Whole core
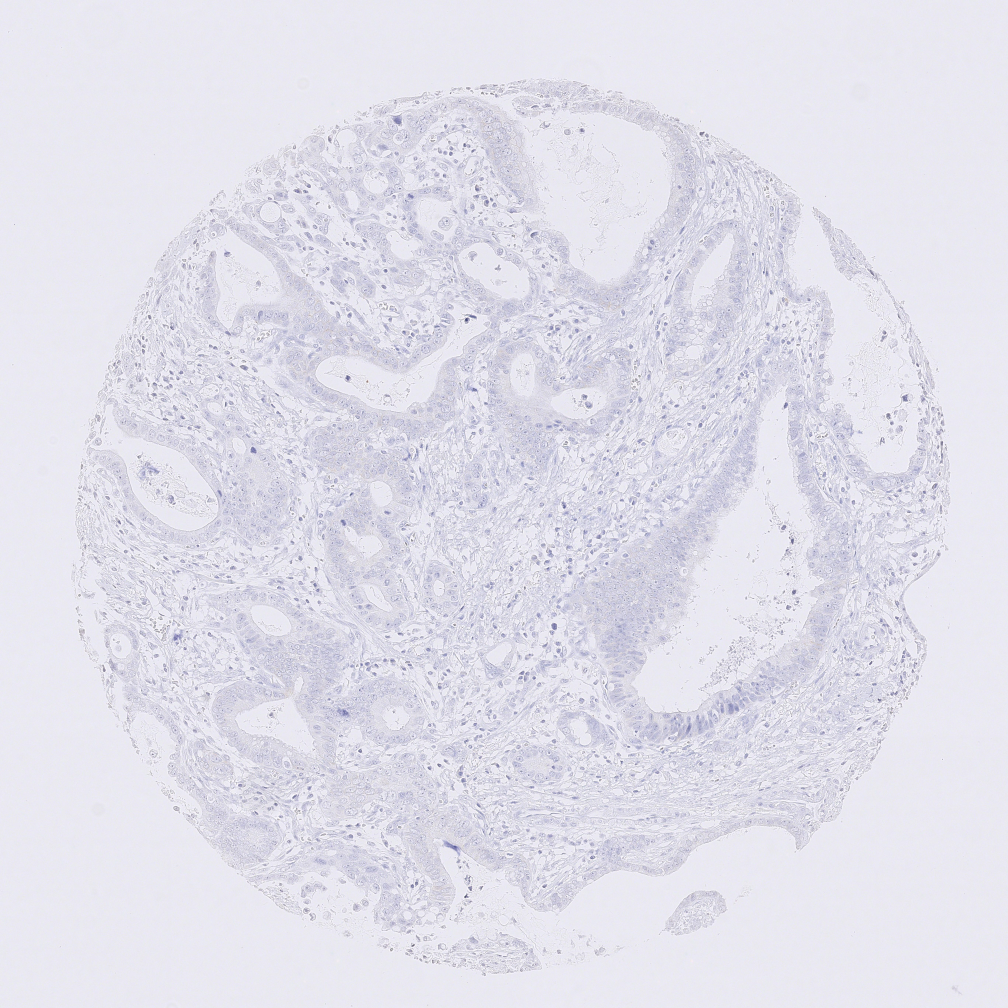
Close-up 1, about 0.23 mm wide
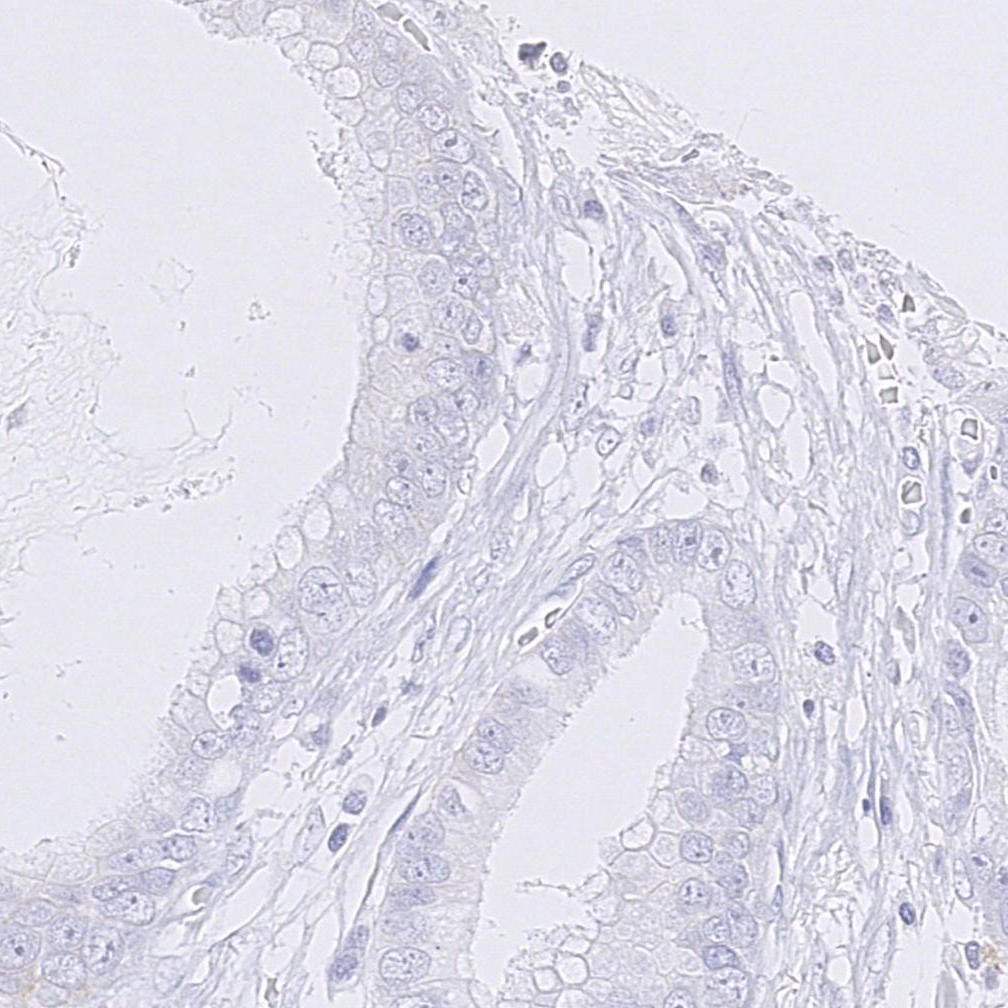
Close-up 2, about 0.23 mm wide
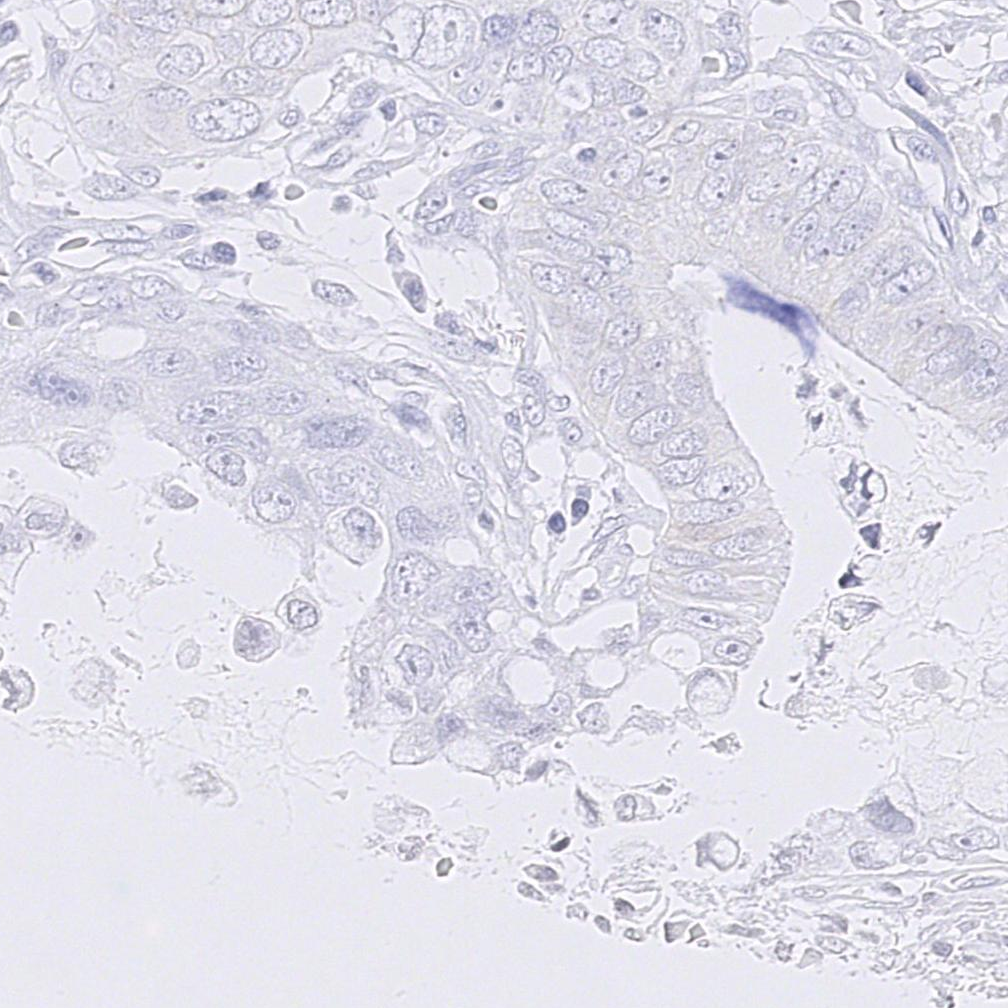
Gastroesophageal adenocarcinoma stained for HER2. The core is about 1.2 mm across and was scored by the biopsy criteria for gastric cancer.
HER2 IHC score: 0
Interpretation: negative